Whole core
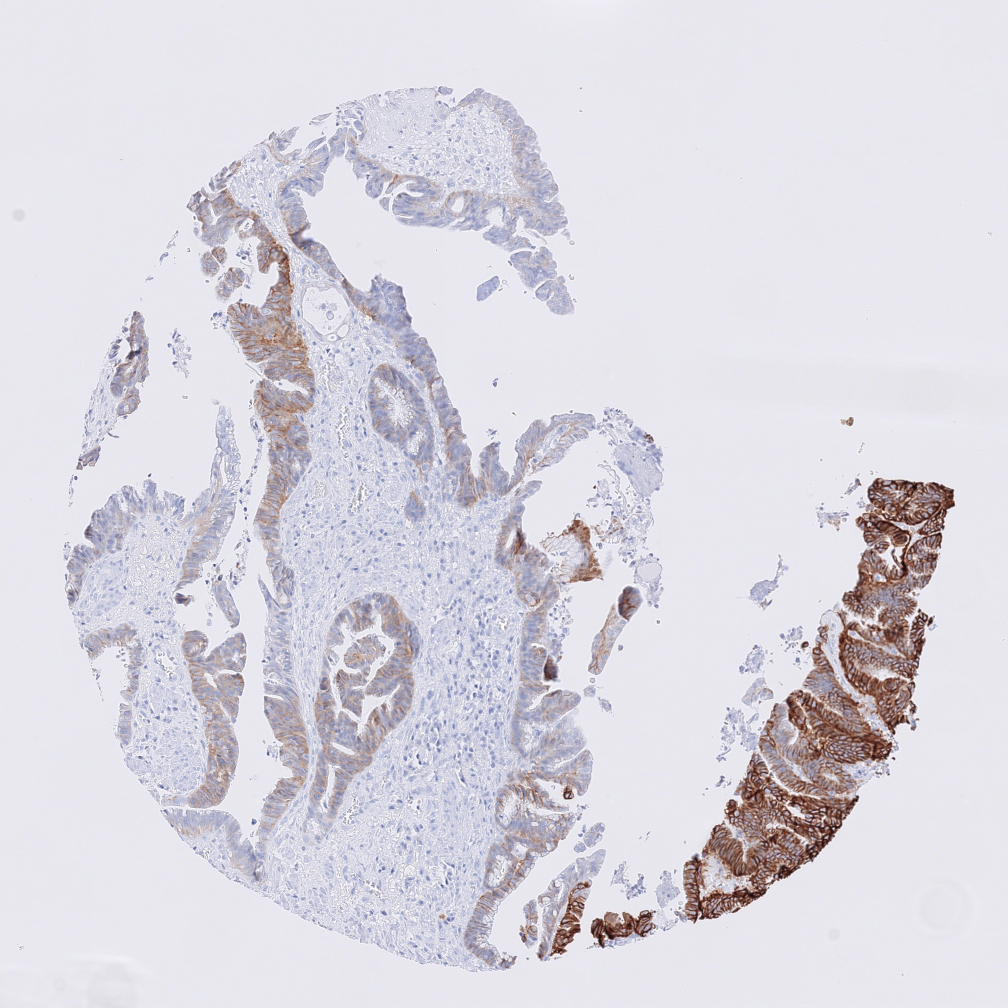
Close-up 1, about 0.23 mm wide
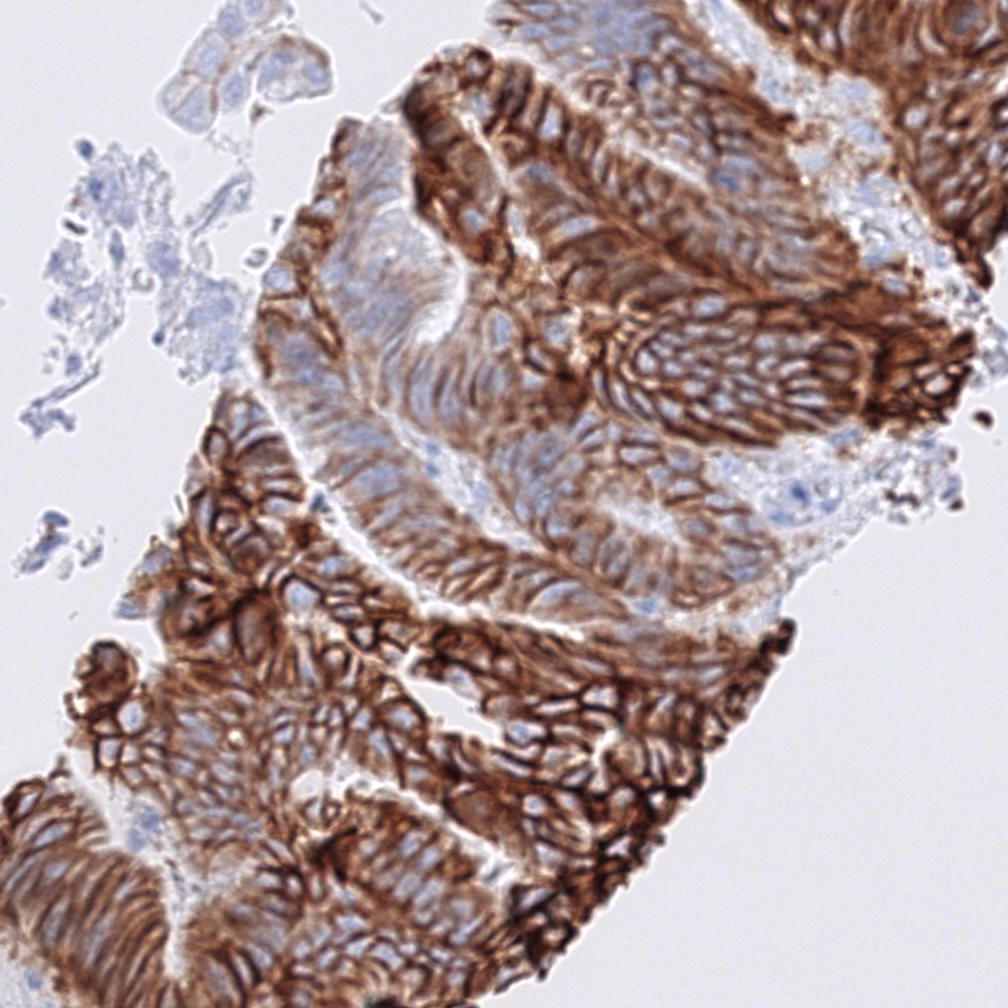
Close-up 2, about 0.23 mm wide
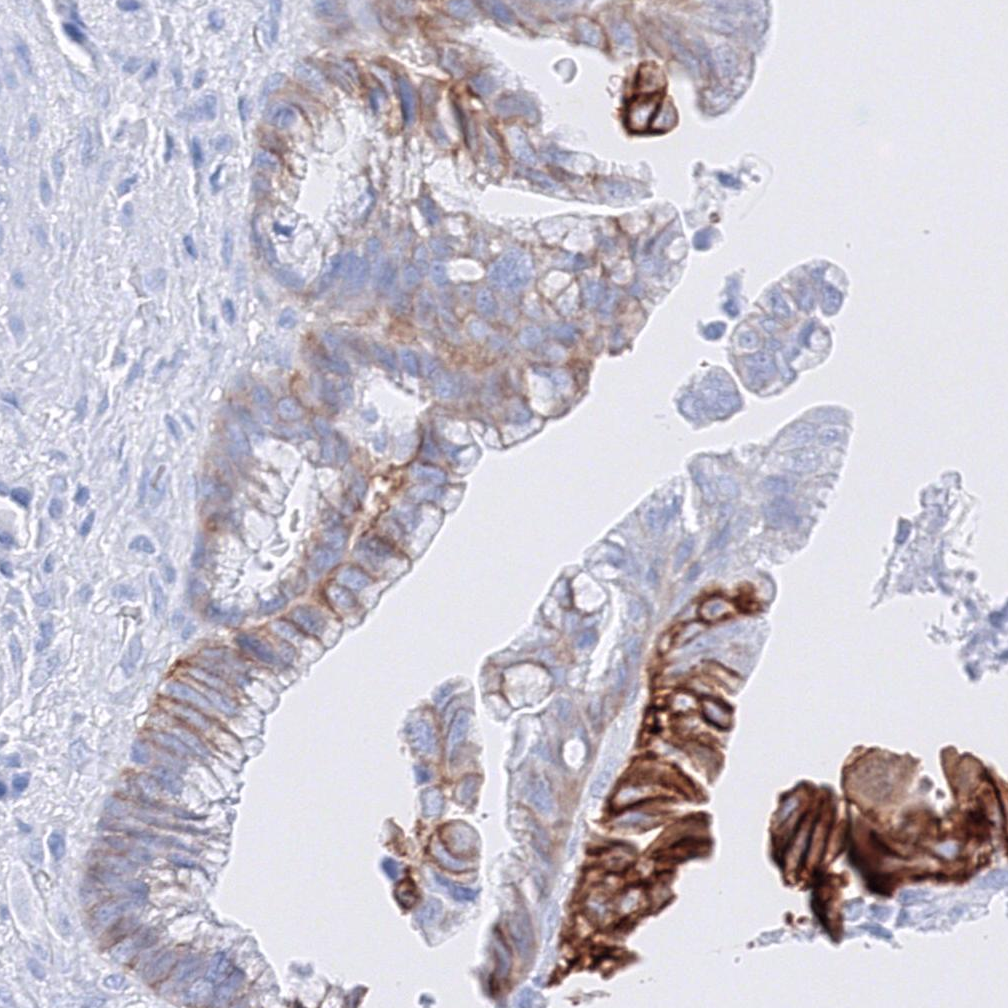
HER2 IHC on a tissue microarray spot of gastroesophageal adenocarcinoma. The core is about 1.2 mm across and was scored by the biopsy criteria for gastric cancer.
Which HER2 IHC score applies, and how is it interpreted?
HER2 score: 3+ (positive).